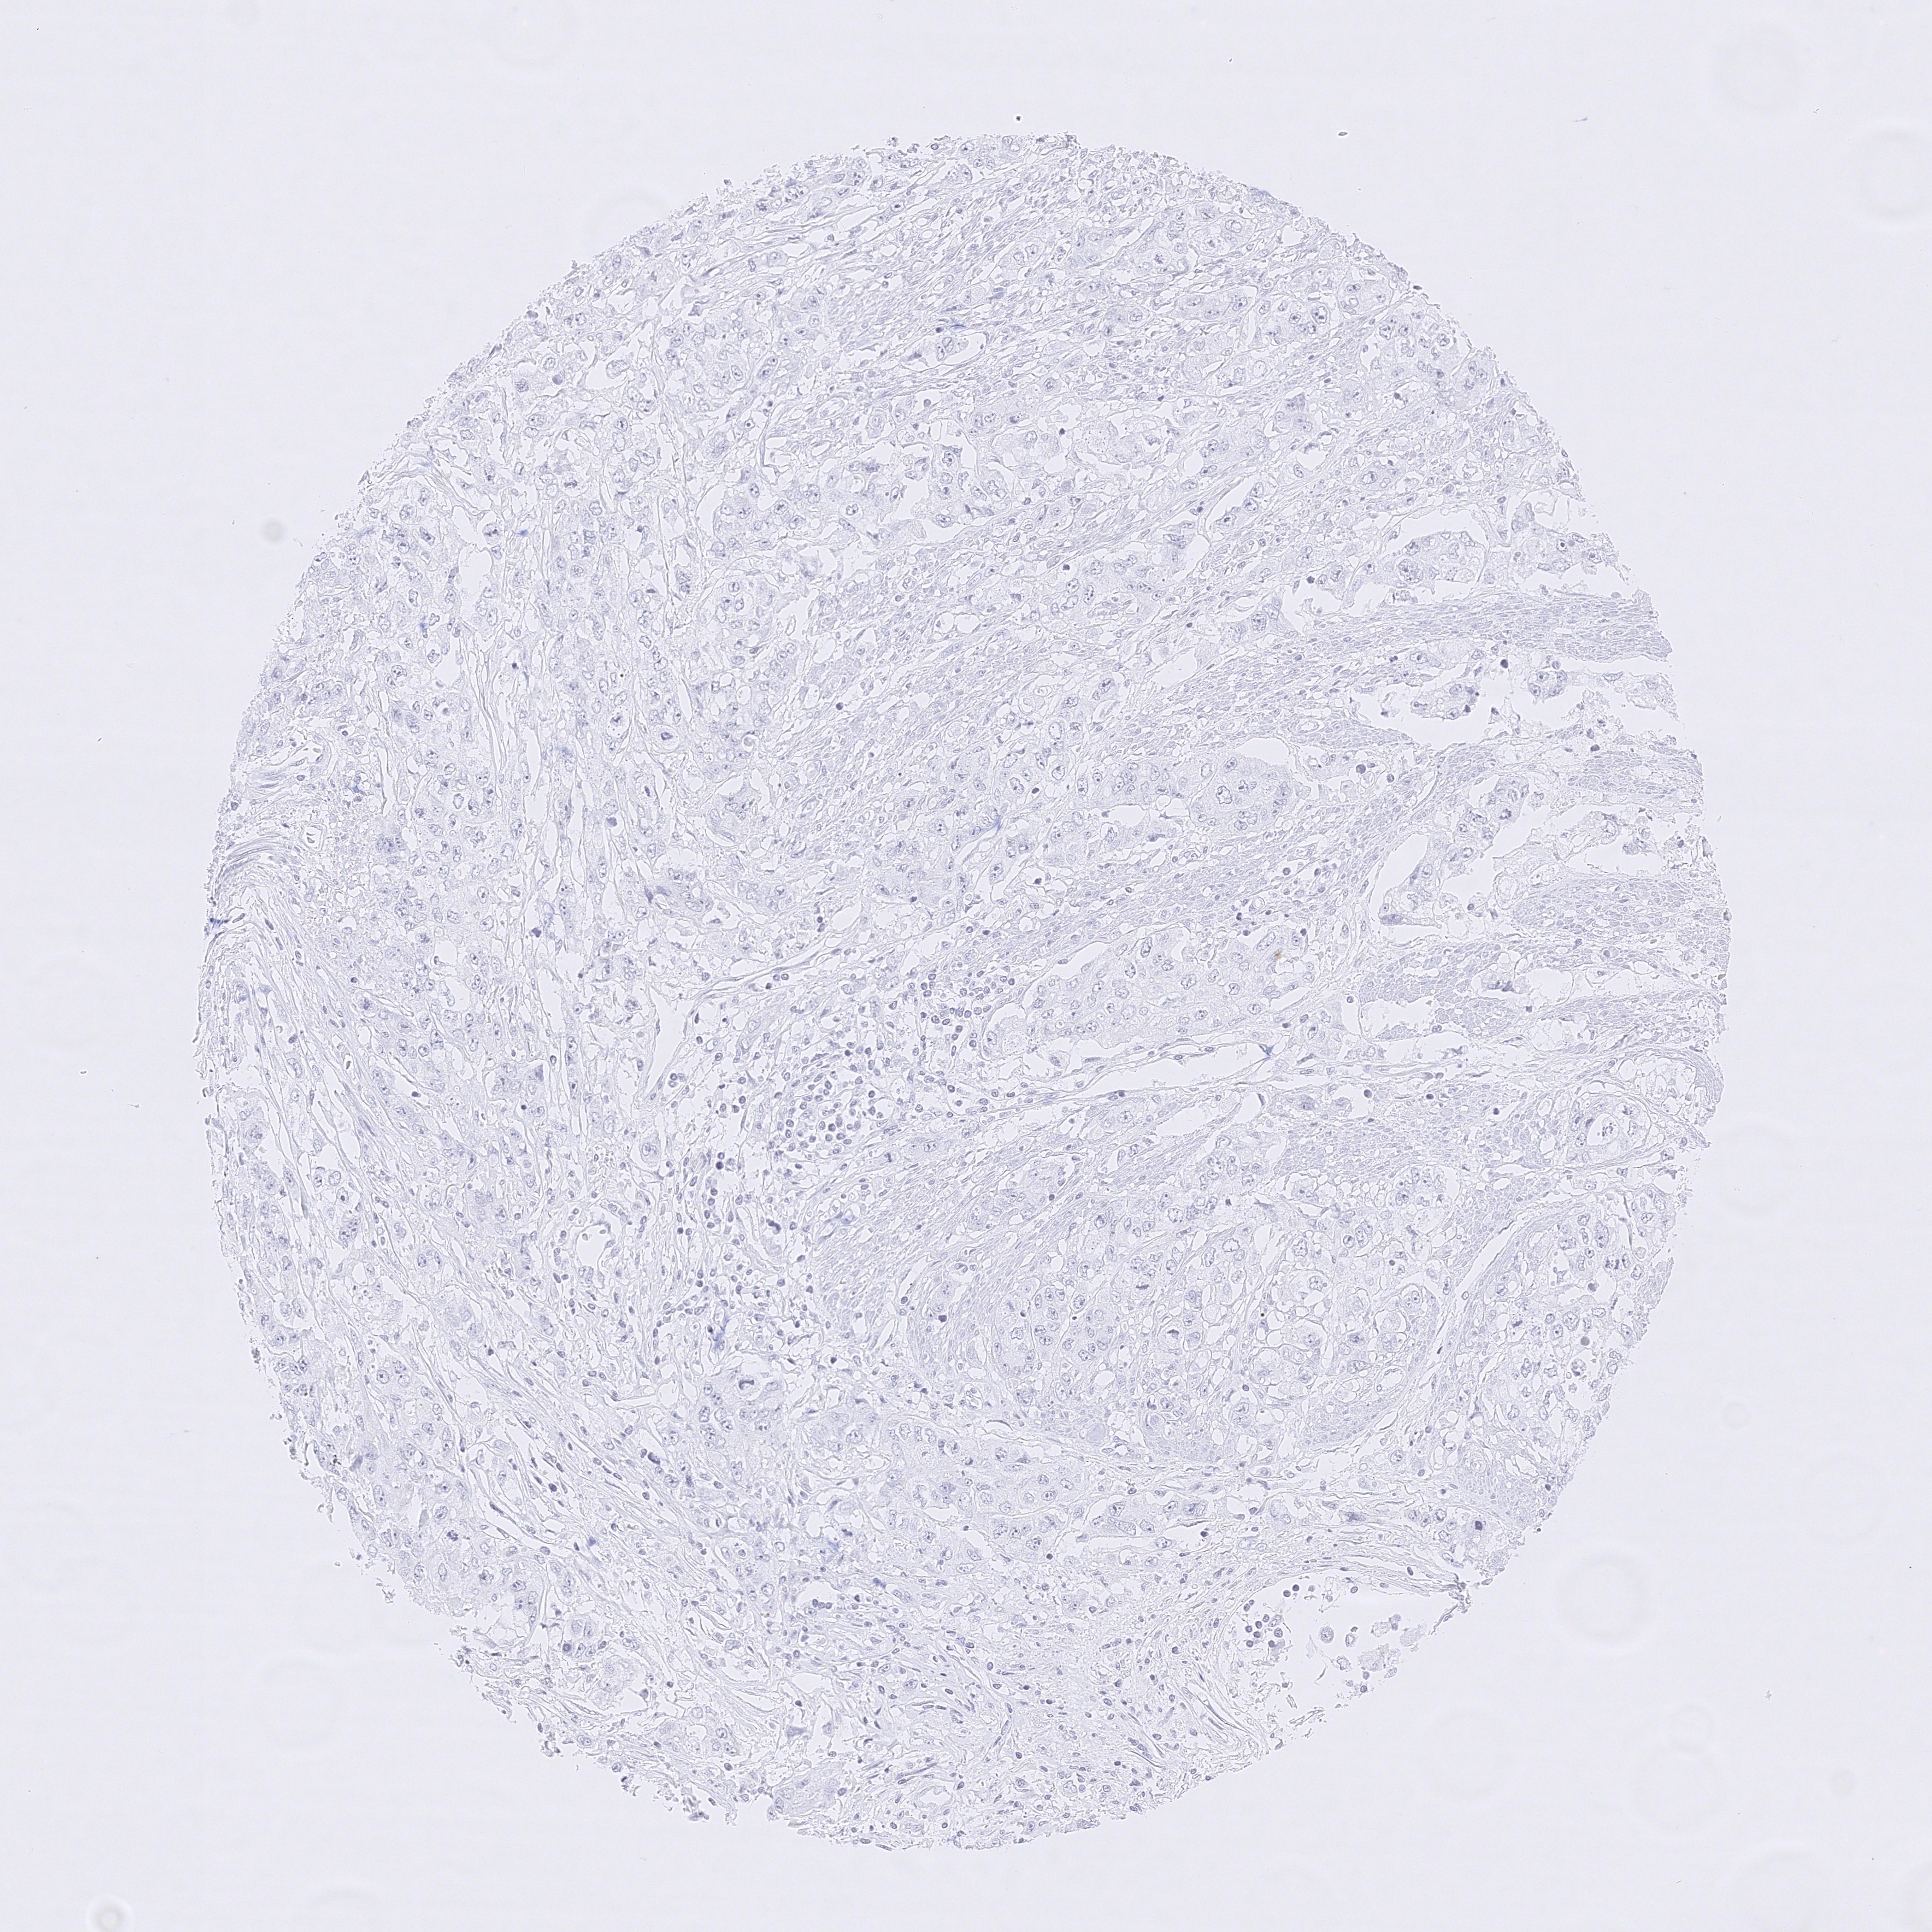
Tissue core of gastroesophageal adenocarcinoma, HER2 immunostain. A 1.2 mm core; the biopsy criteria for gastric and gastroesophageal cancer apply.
IHC score: 0
Interpretation: negative